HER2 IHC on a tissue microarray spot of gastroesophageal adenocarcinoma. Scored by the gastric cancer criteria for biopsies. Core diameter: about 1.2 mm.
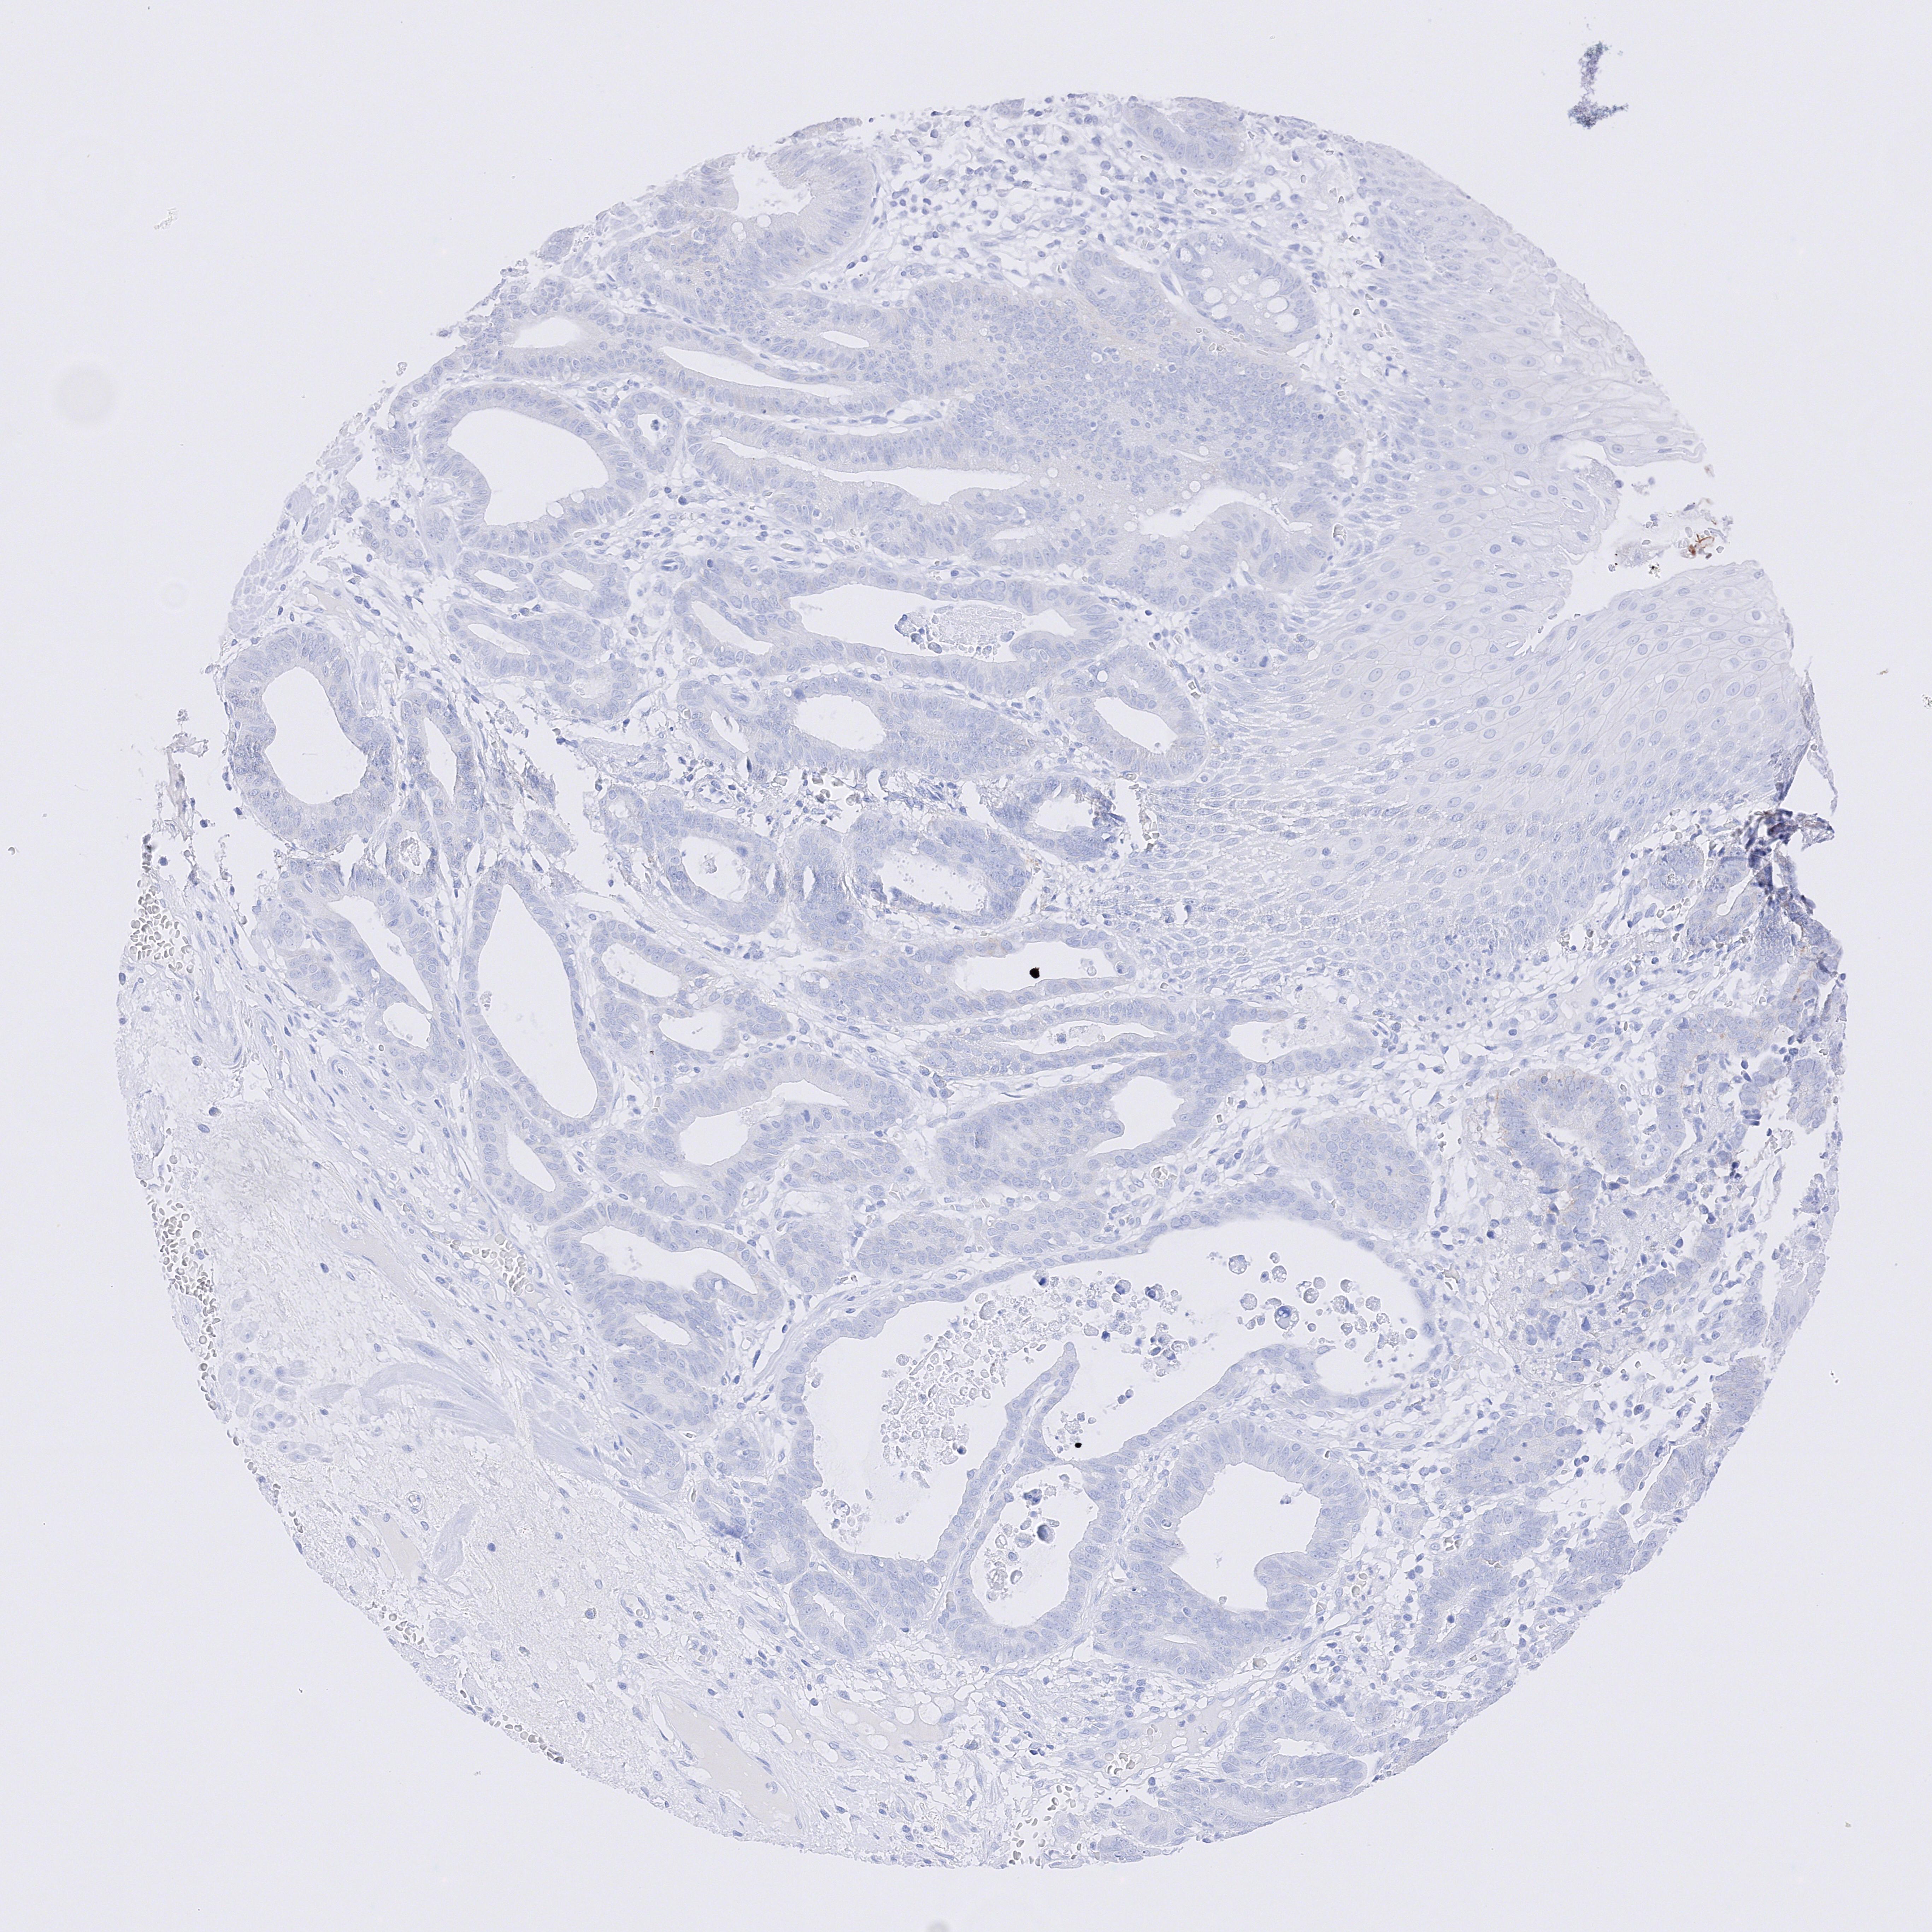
Score 0, which is negative.